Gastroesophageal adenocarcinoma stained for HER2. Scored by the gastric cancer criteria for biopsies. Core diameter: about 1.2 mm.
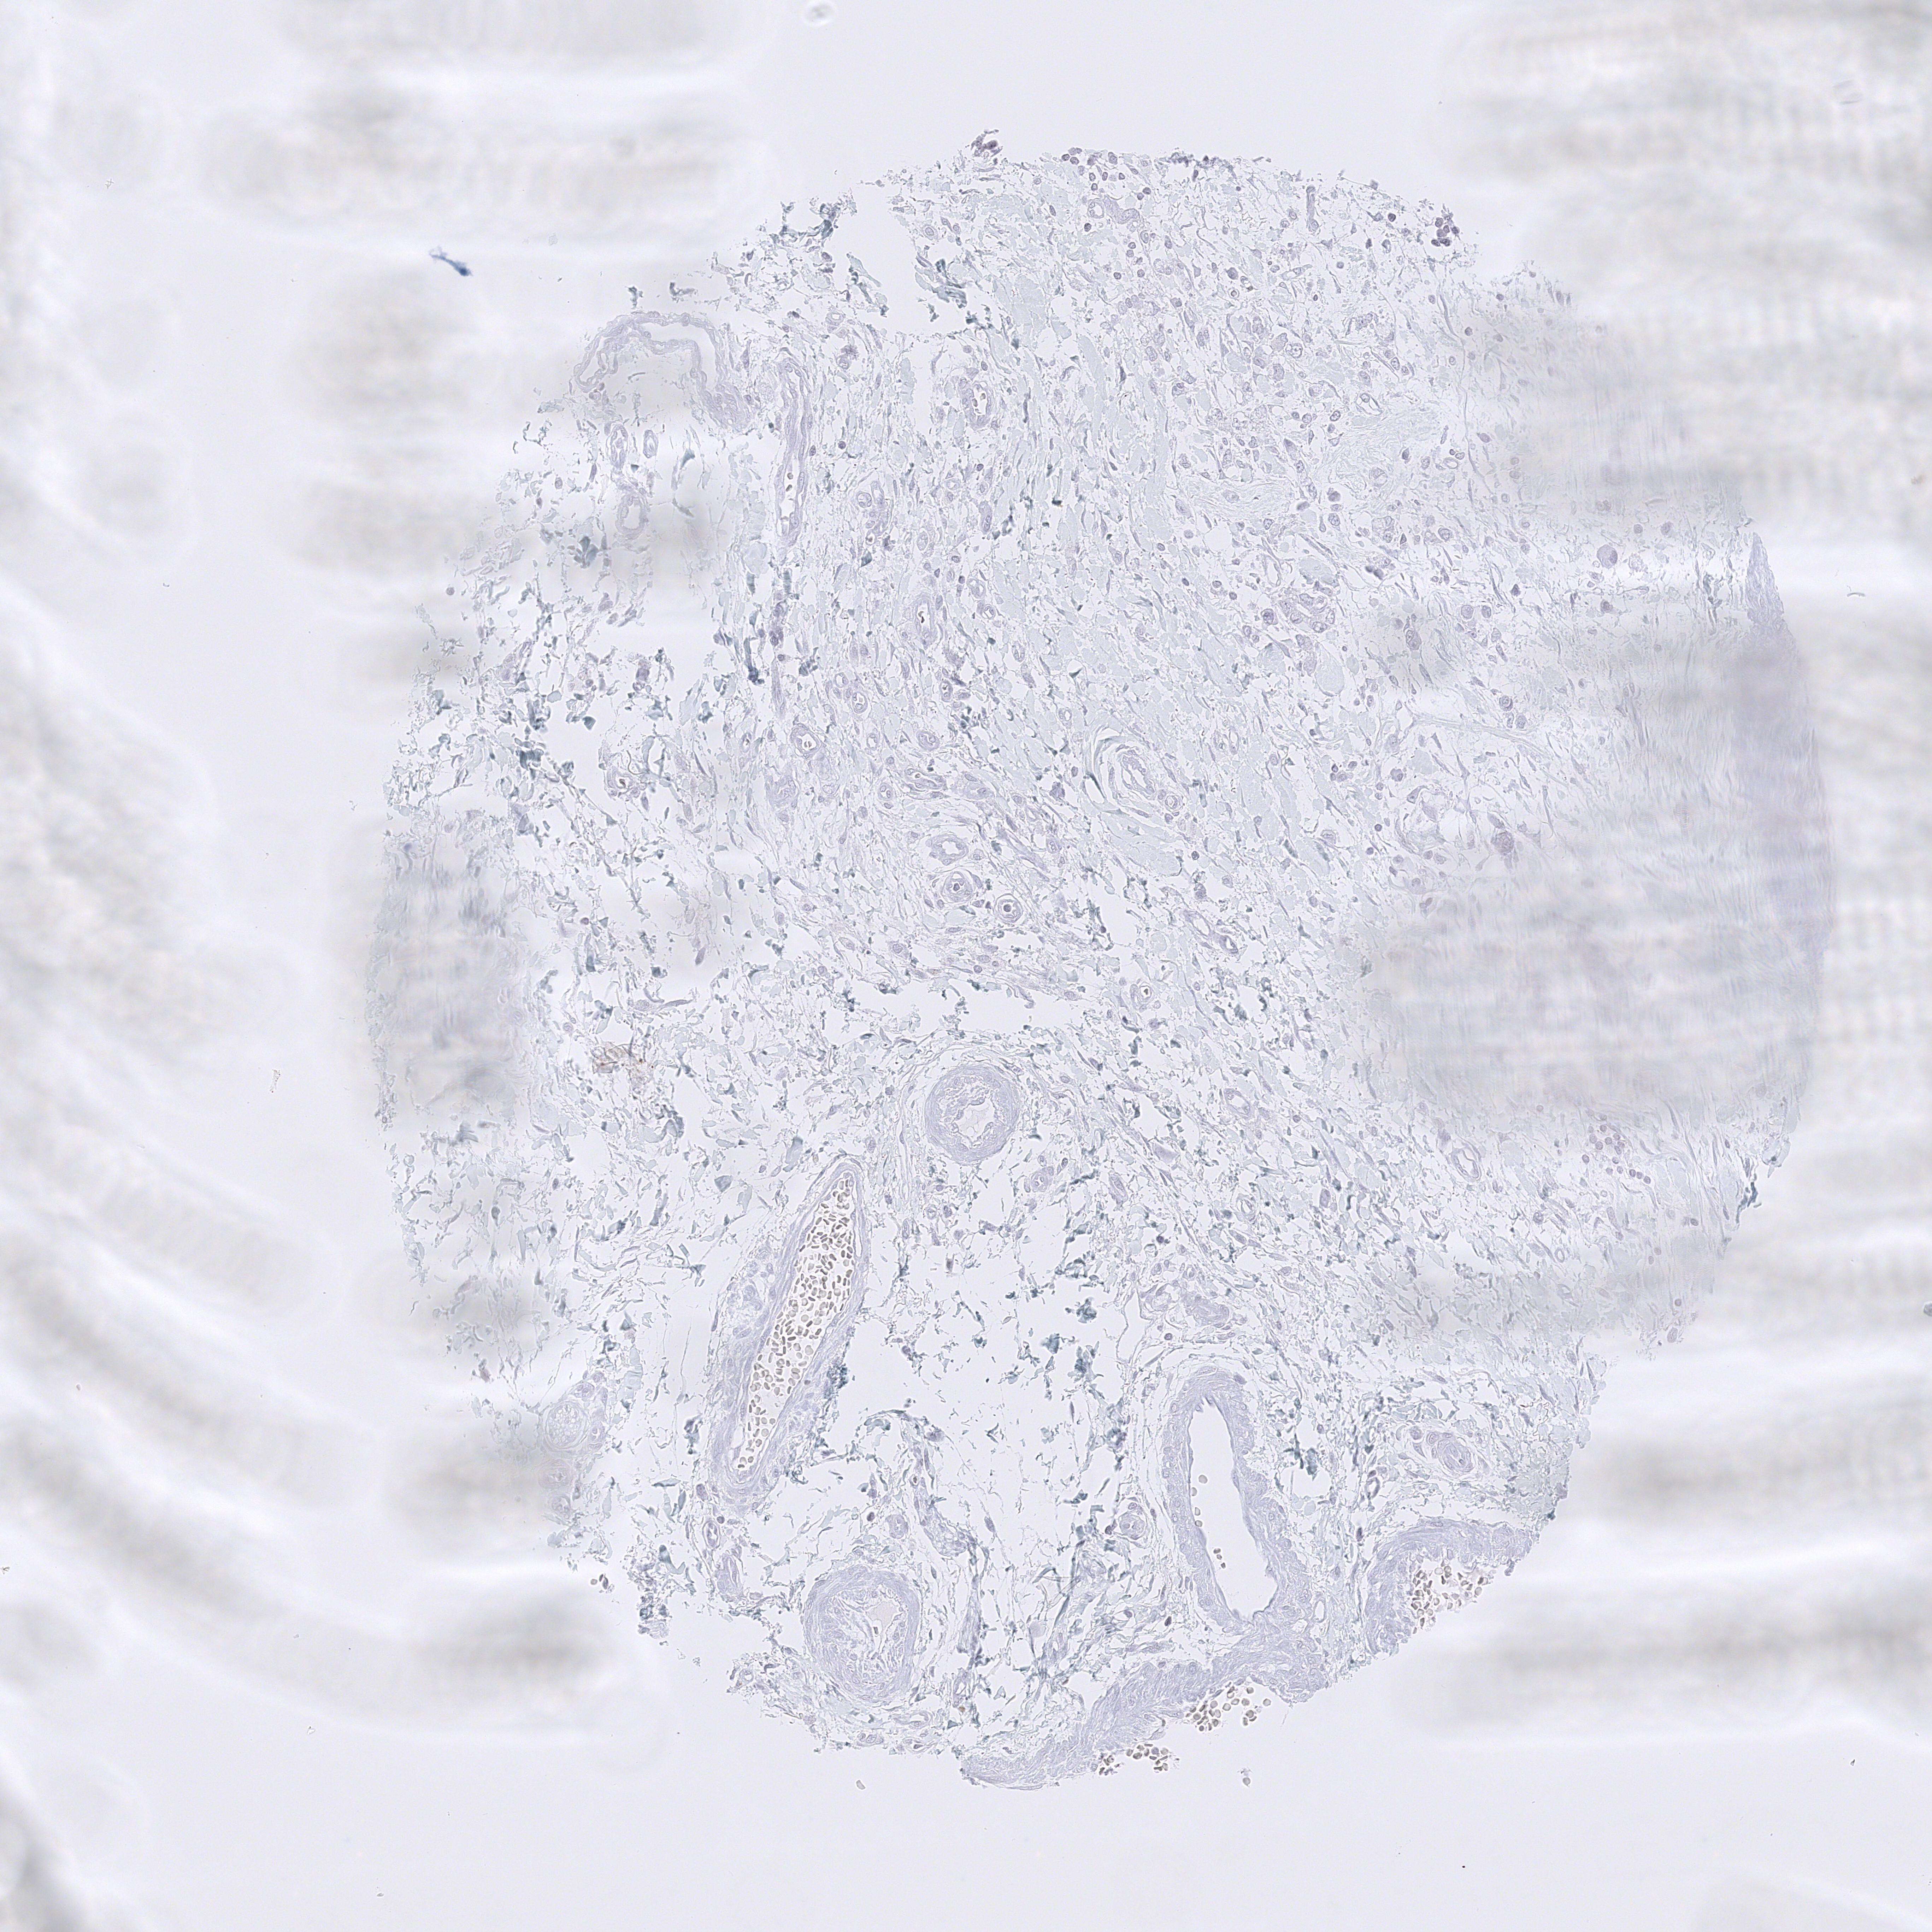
HER2 score 0, defined as no membrane staining, or staining in fewer than 5 tumor cells. The result is negative.